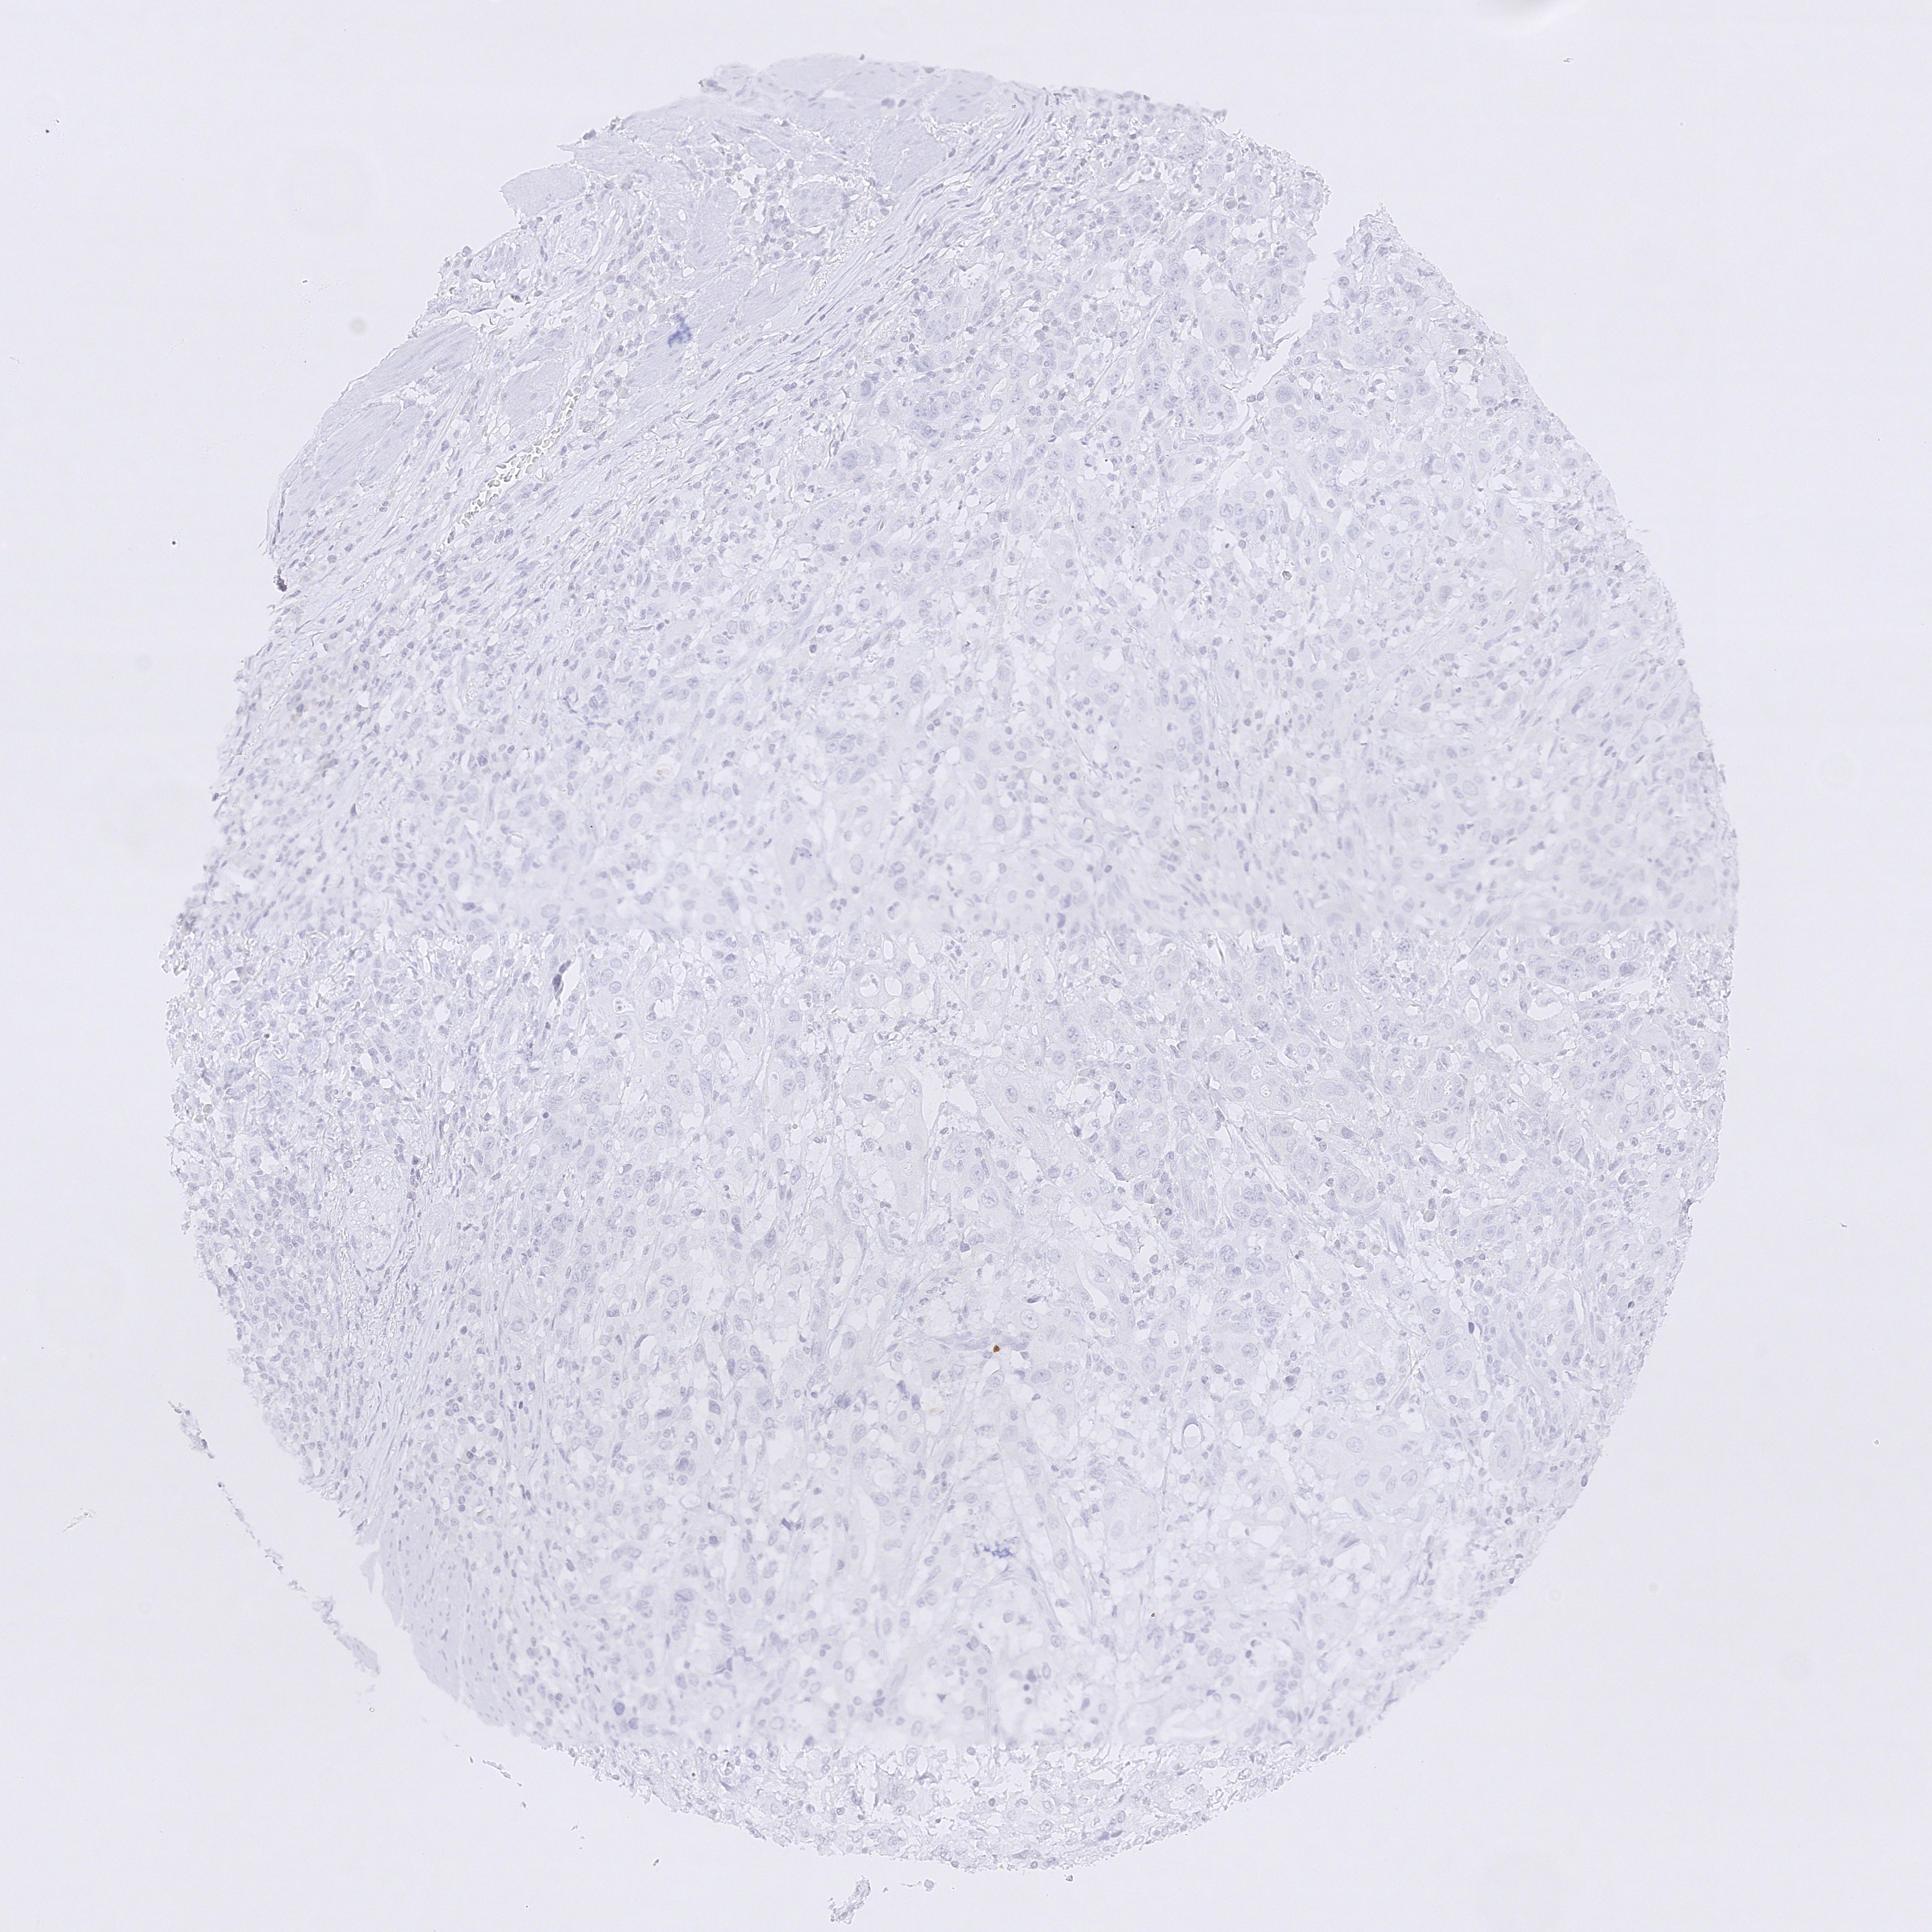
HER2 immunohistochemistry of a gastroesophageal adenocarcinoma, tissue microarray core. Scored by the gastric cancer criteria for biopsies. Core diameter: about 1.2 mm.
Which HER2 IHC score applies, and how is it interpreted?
Negative for HER2 by immunohistochemistry (score 0).